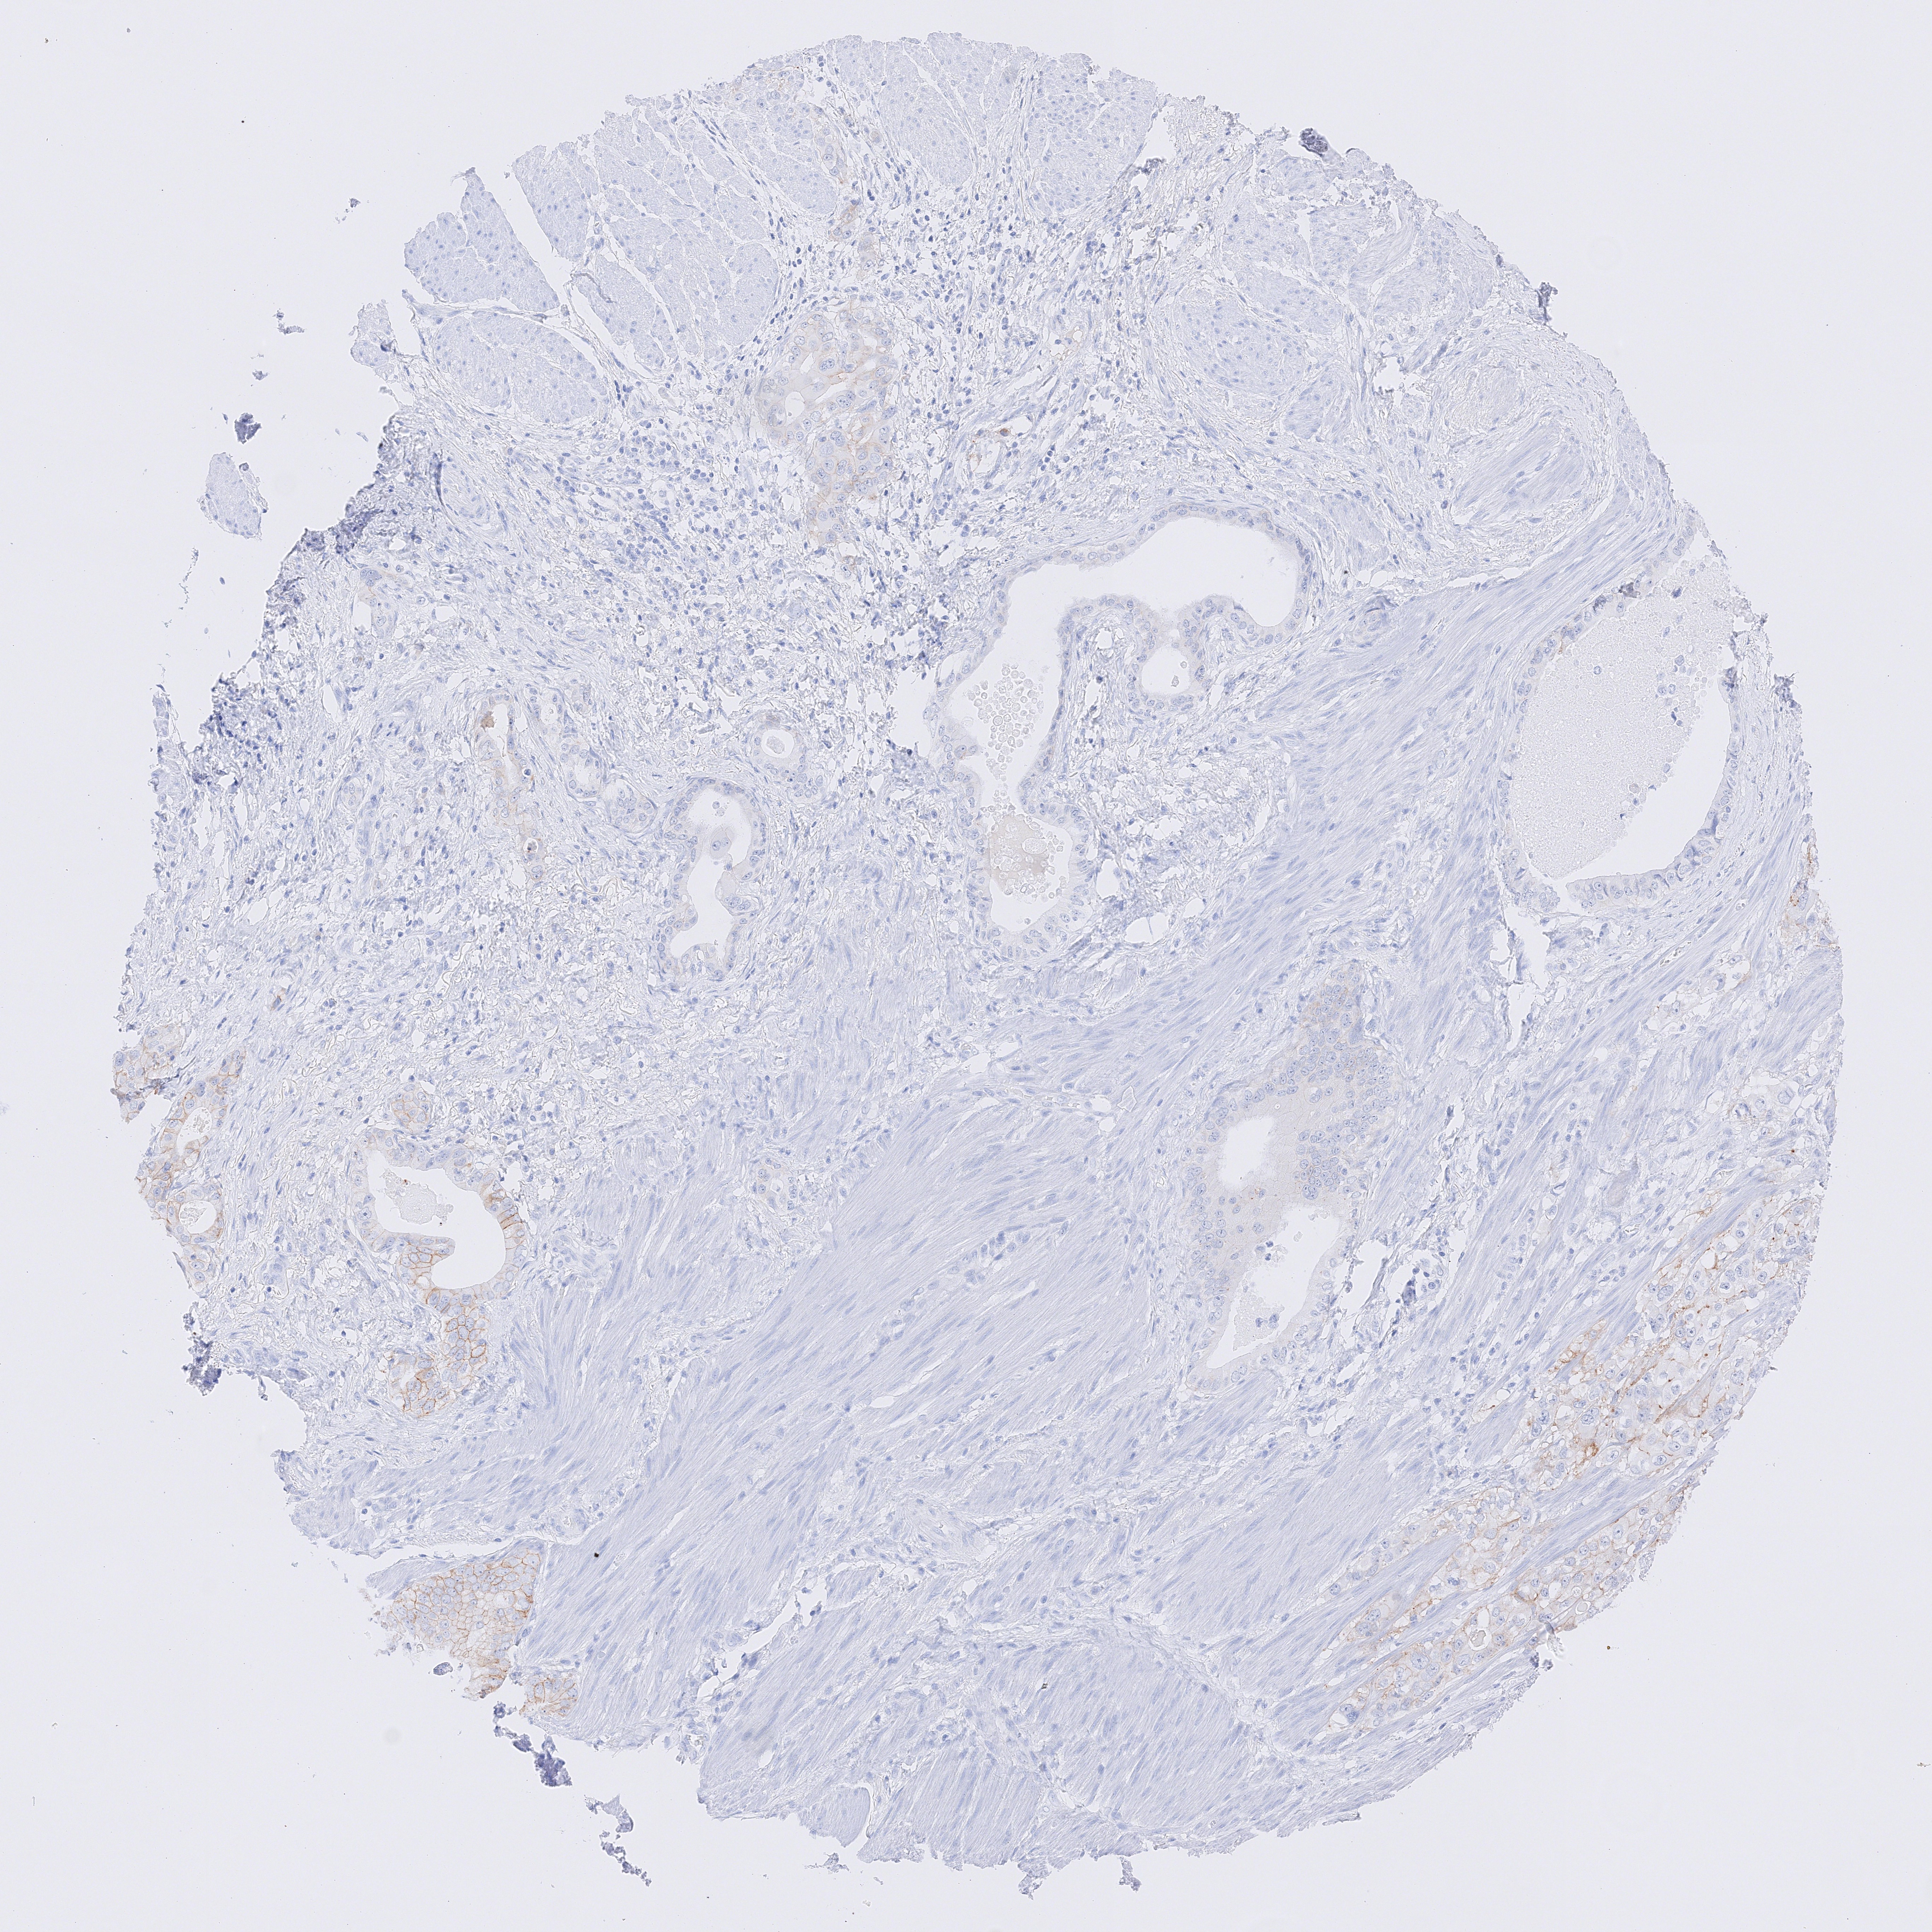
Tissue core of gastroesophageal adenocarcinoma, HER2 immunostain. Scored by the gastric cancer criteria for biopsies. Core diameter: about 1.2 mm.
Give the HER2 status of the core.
HER2 status: negative.